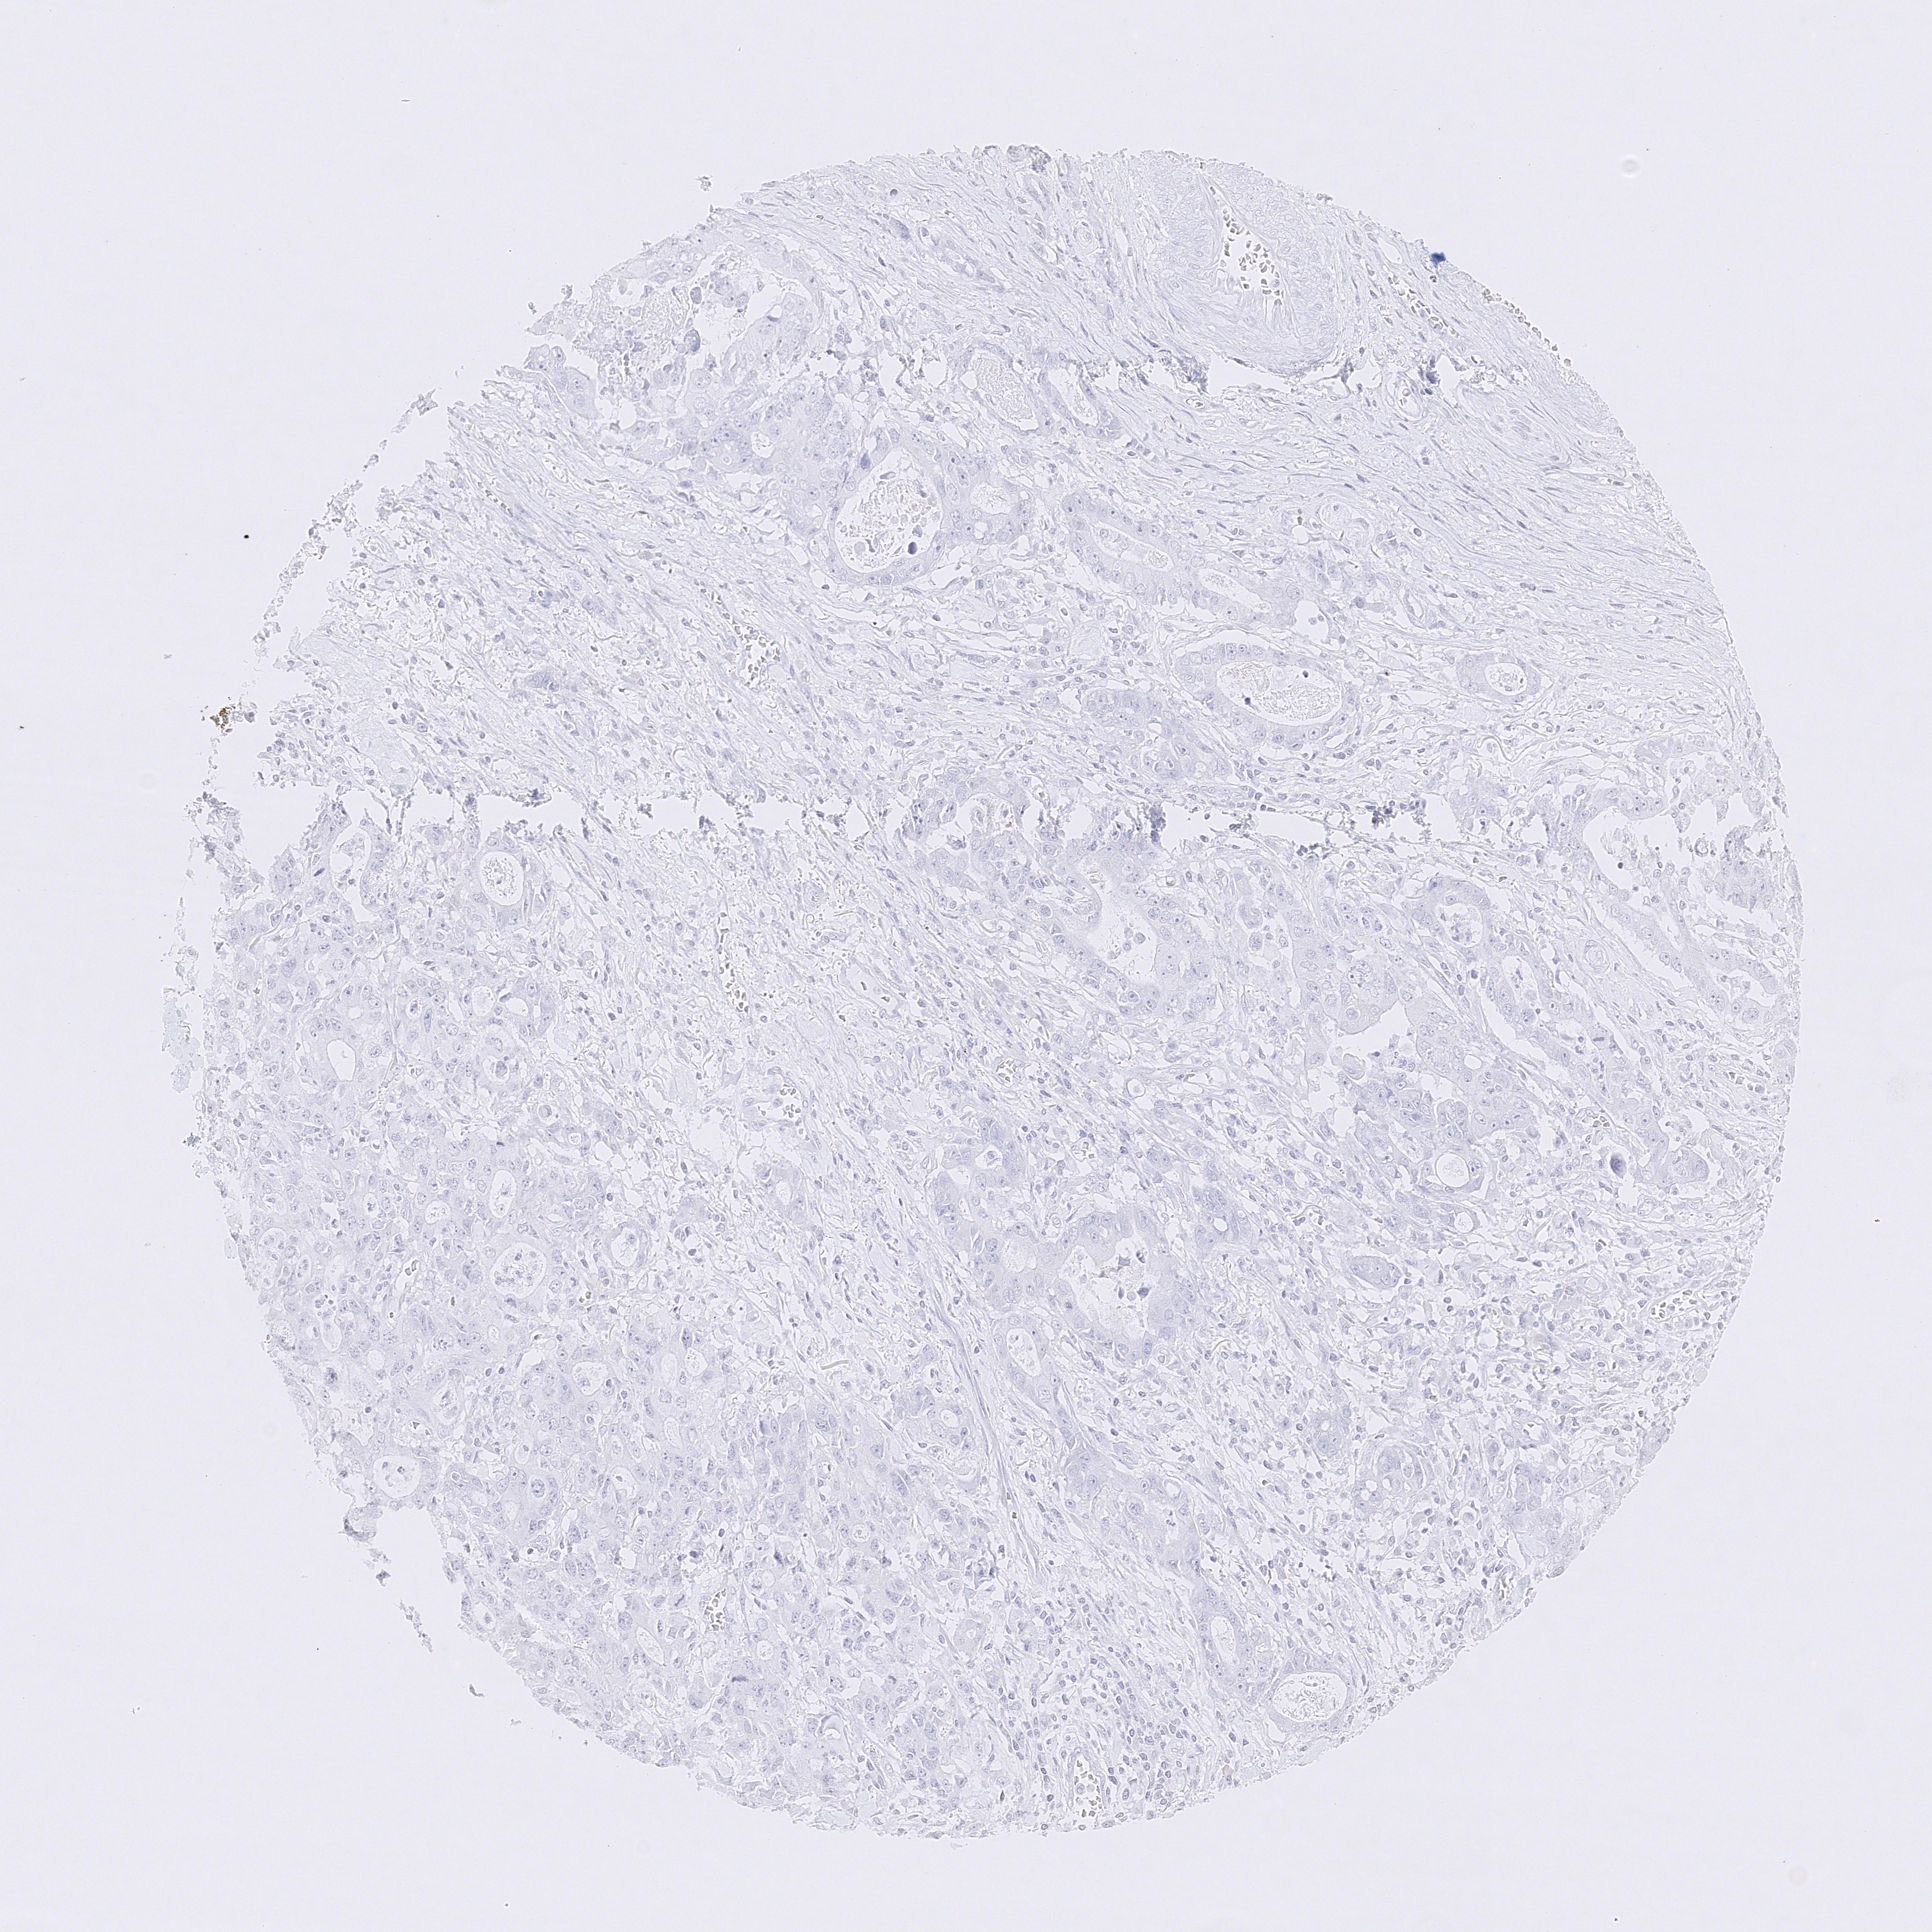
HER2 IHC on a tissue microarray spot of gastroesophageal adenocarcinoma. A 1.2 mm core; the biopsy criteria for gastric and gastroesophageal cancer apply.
HER2 IHC score: 0
Interpretation: negative